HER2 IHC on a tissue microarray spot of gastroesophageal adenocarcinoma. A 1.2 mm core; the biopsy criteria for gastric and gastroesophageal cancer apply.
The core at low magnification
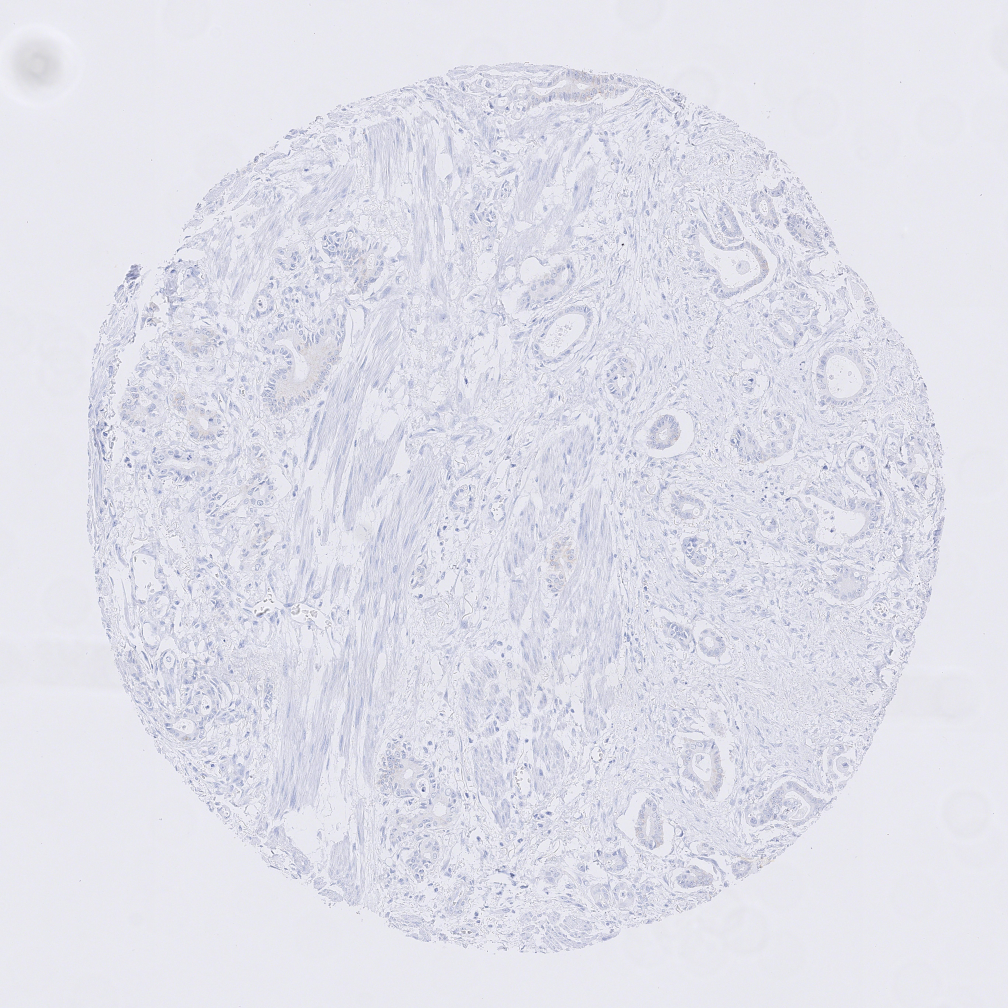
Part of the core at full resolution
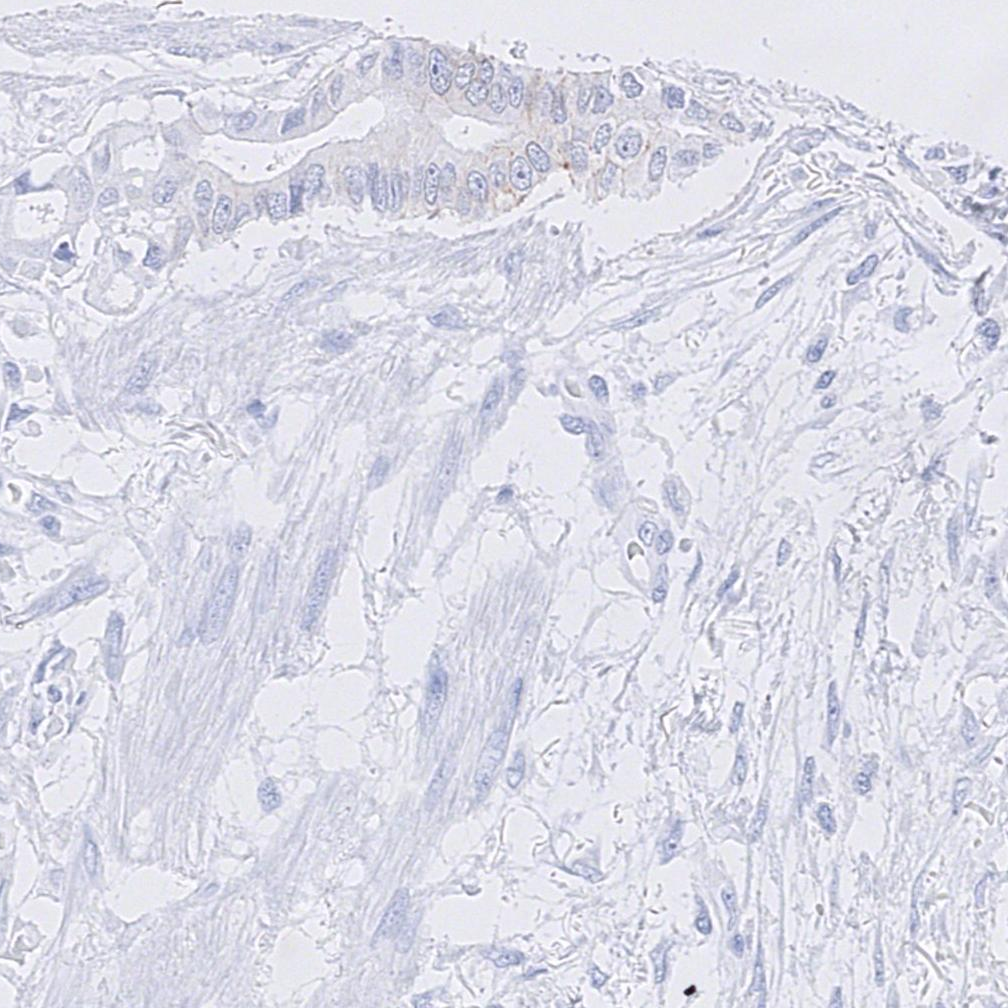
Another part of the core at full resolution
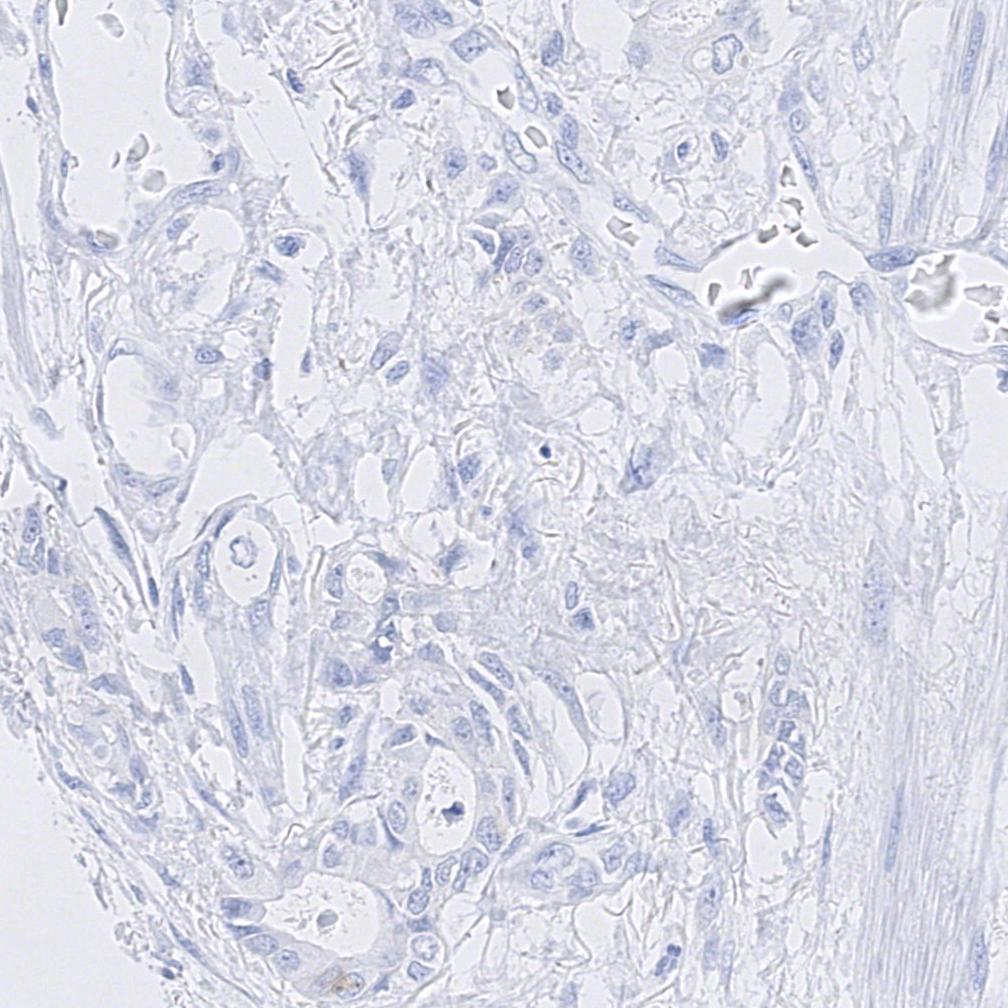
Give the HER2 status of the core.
This core's HER2 status is negative.